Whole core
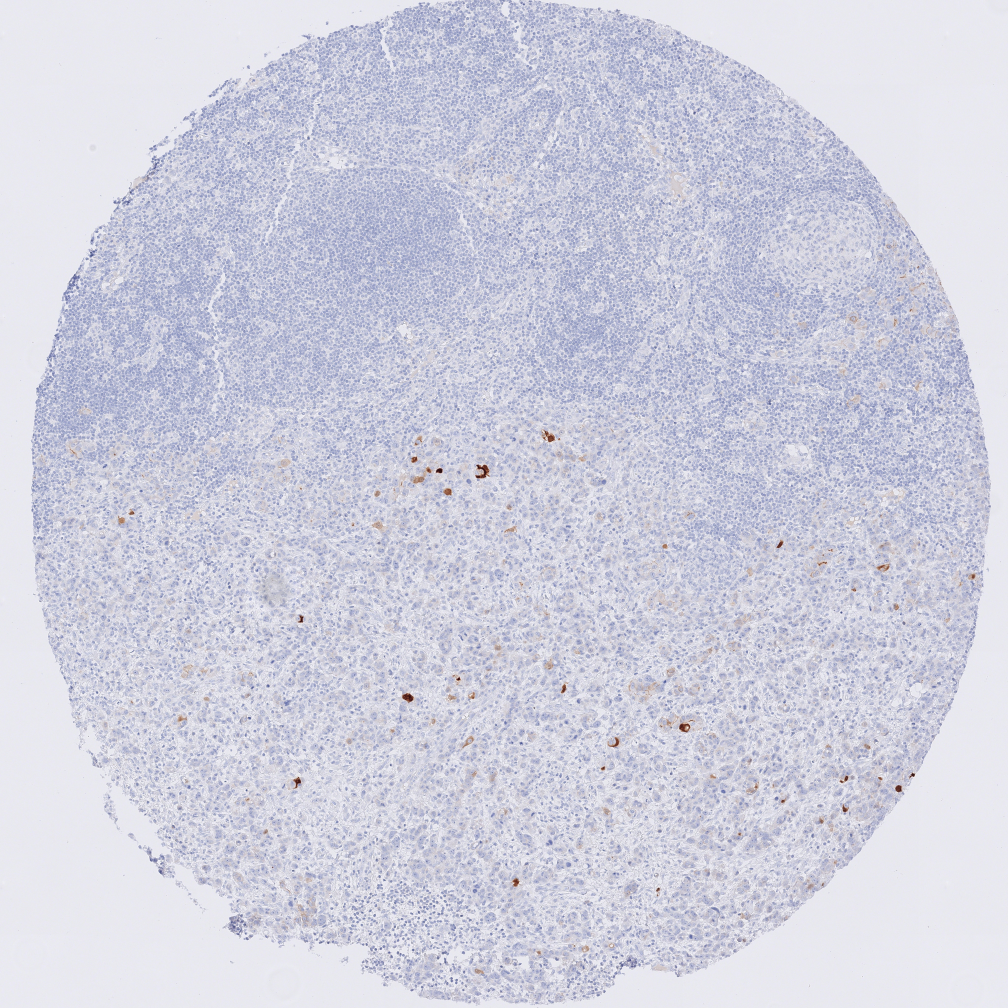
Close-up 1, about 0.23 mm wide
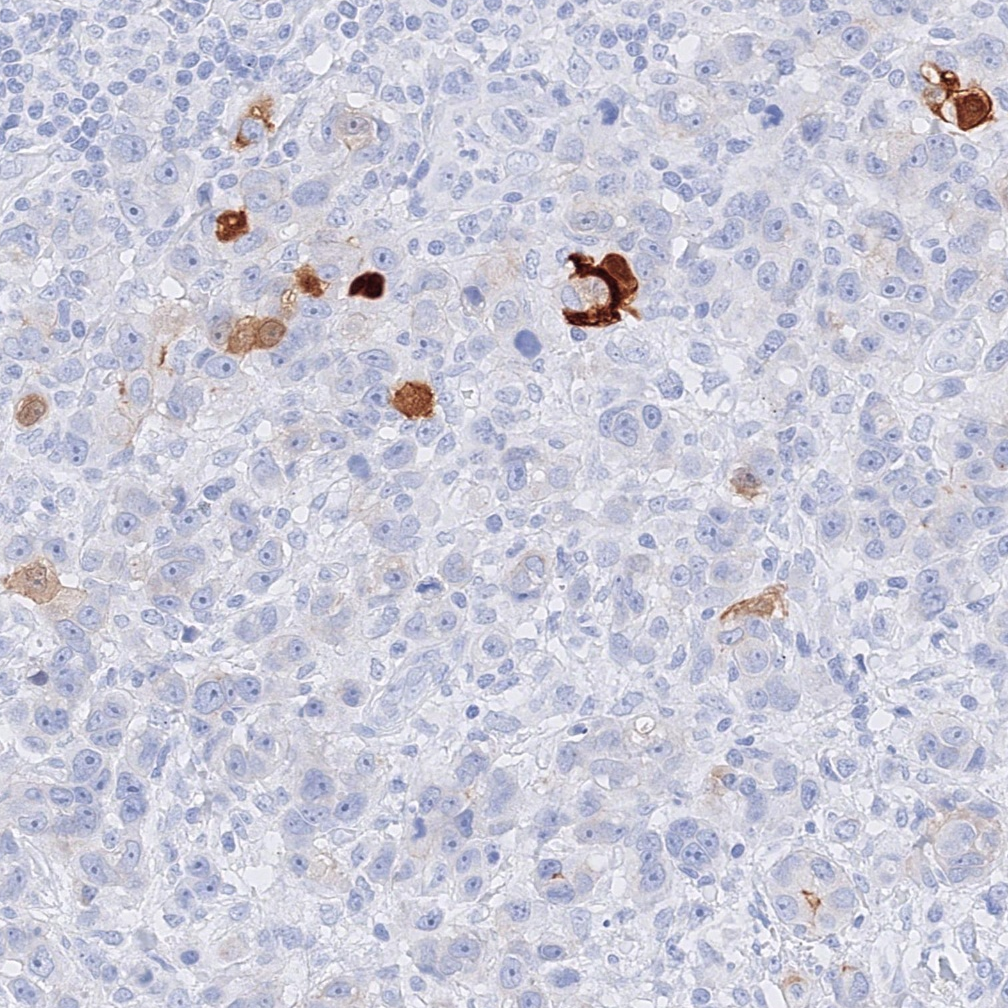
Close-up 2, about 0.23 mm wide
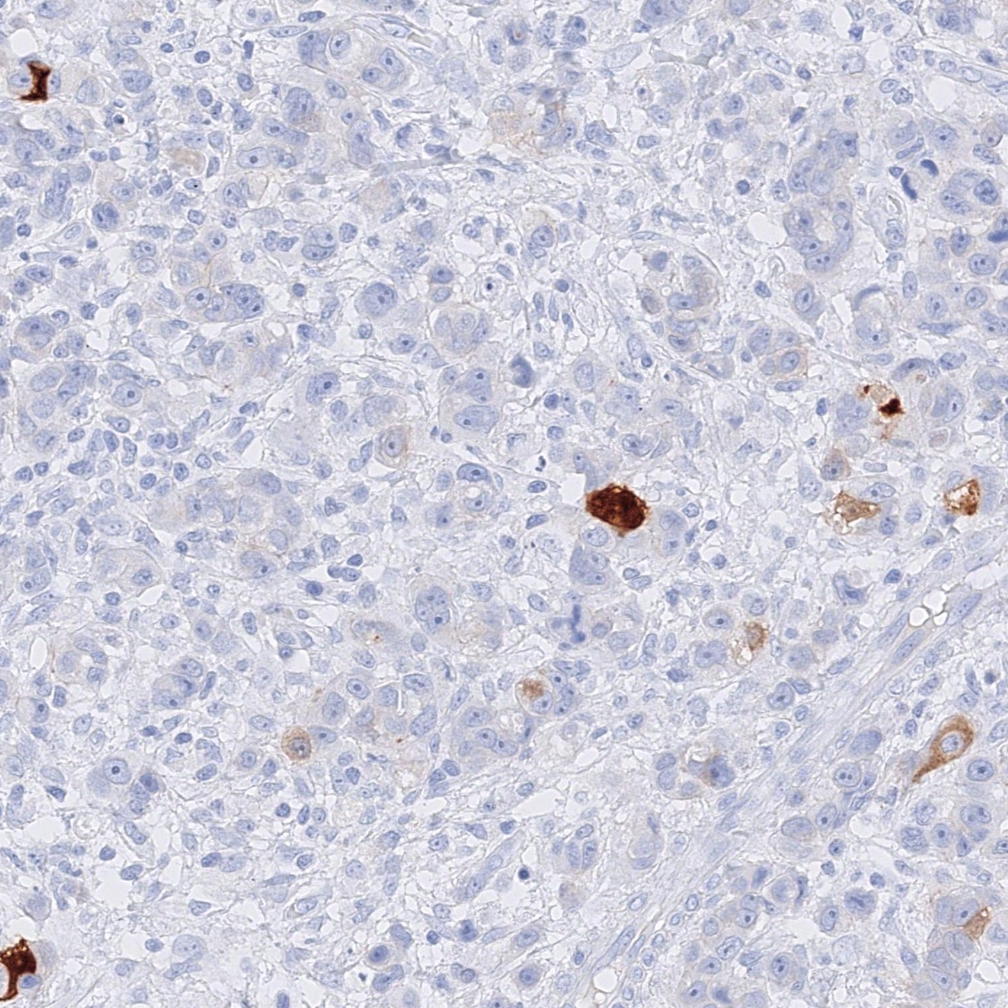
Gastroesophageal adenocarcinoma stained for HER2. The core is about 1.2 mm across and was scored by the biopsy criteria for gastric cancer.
HER2 status: negative